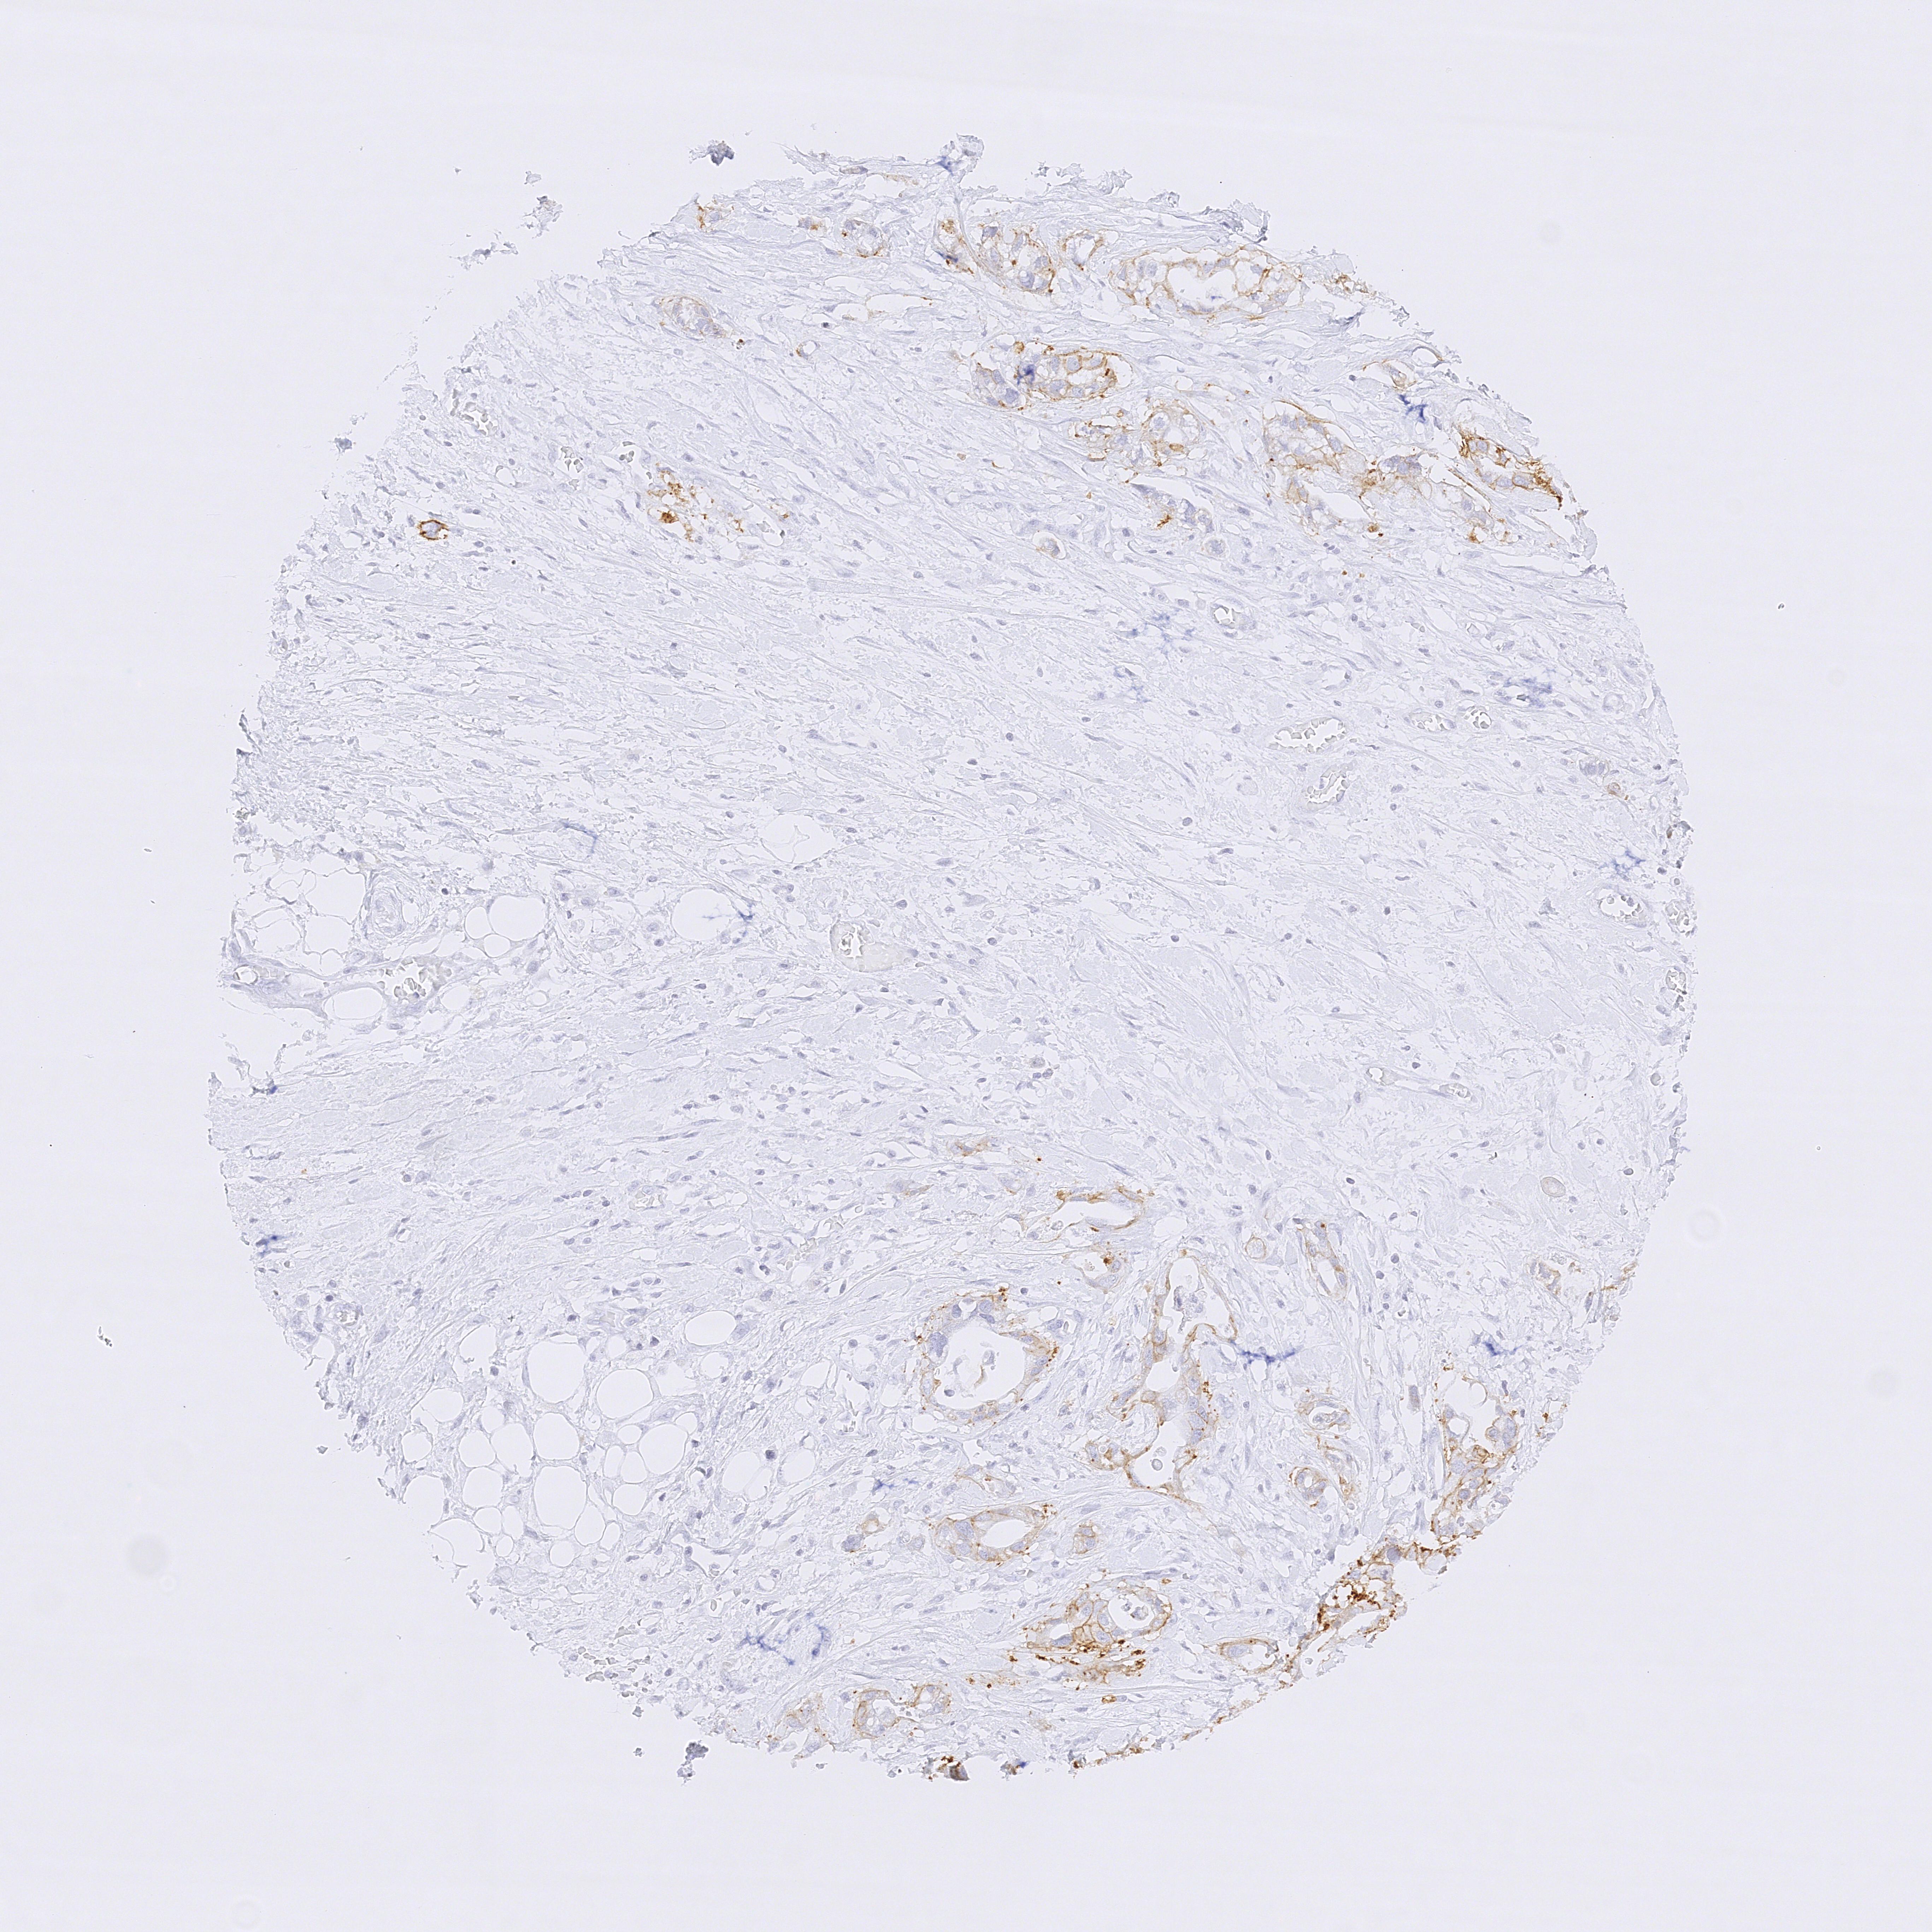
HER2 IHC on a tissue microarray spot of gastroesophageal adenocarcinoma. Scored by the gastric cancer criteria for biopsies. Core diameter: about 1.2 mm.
HER2 score: 1+
Interpretation: negative